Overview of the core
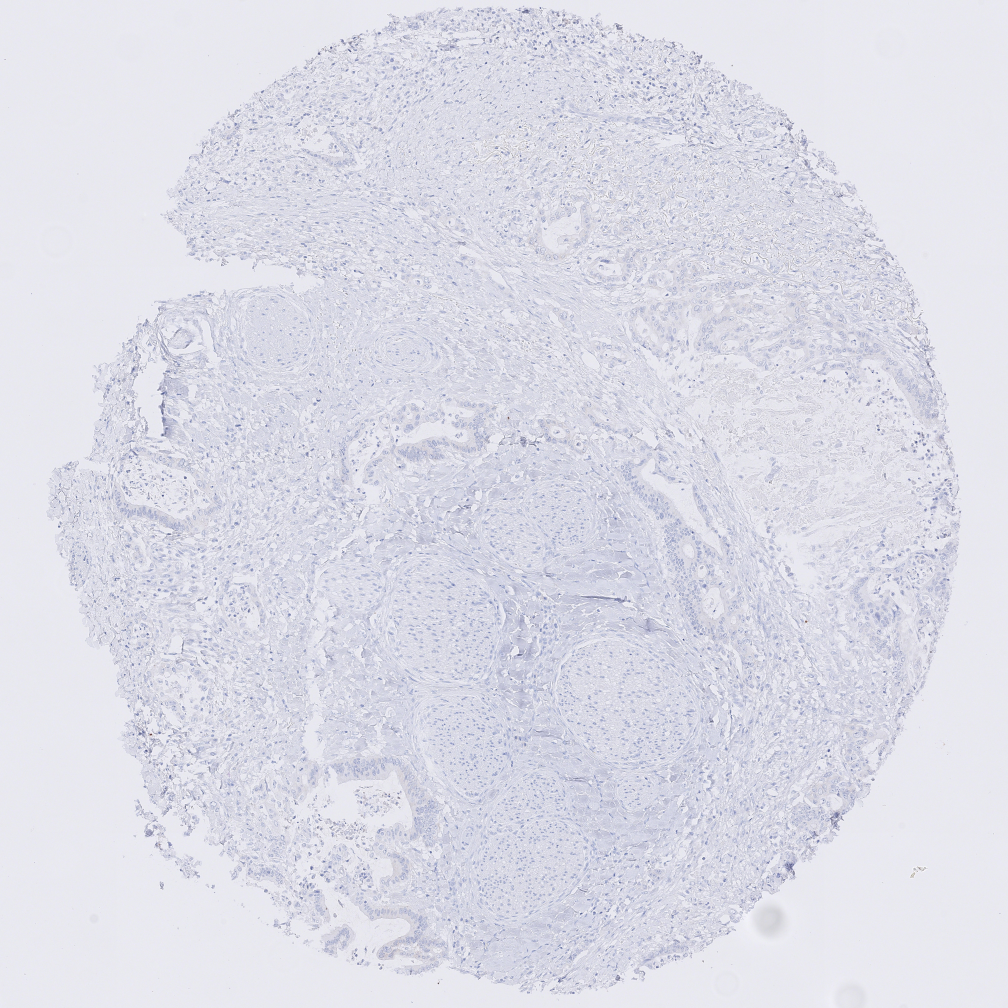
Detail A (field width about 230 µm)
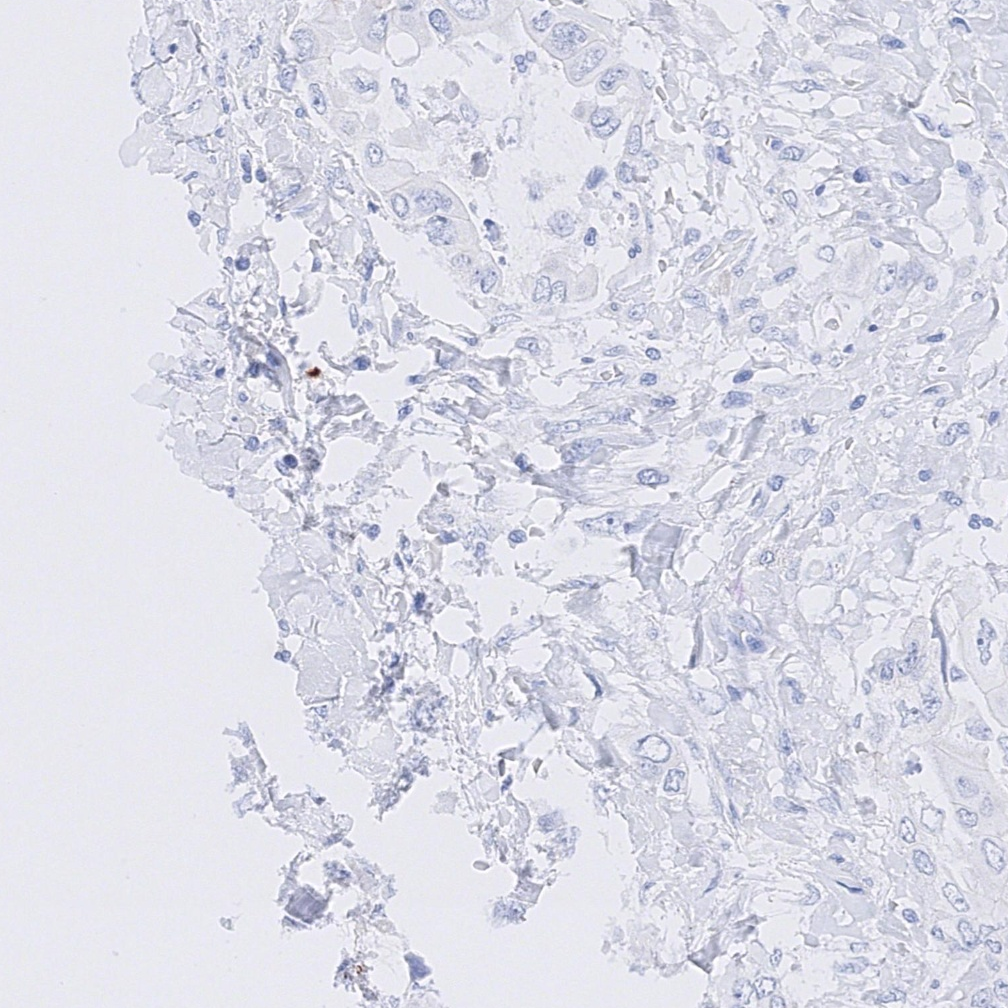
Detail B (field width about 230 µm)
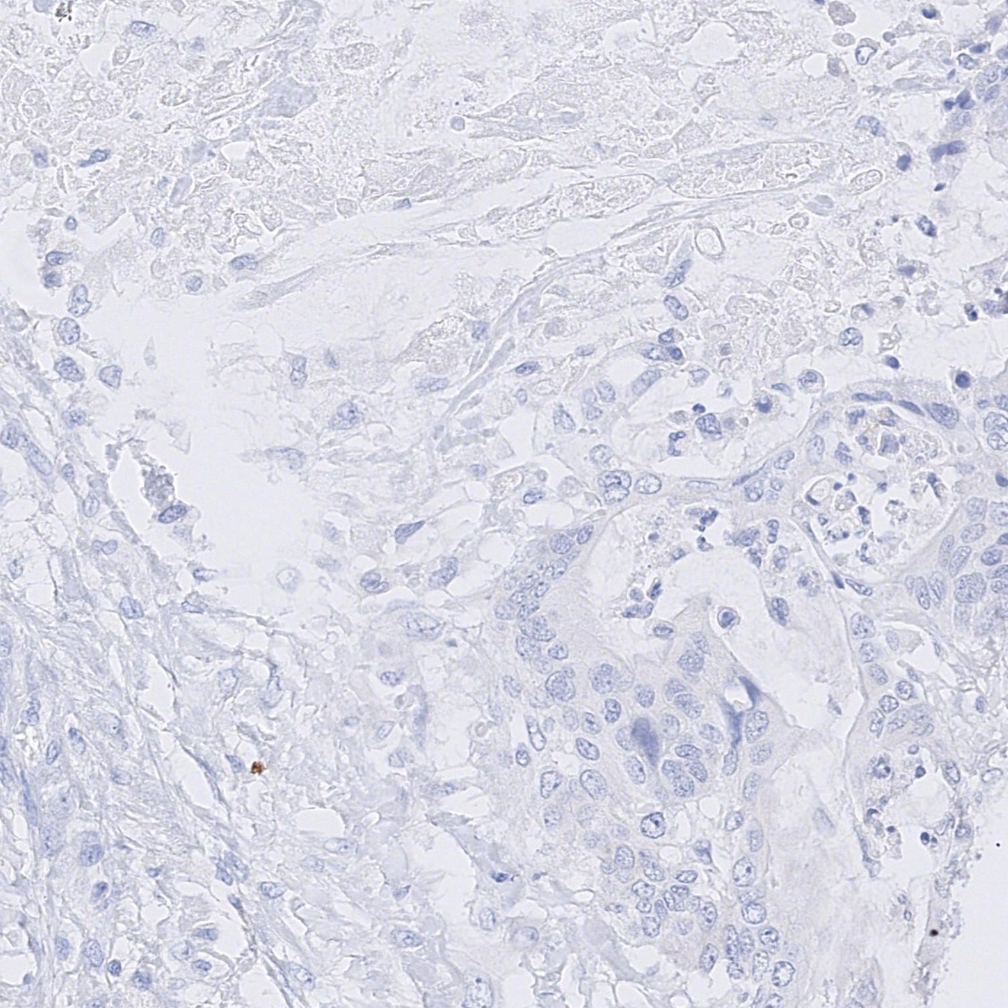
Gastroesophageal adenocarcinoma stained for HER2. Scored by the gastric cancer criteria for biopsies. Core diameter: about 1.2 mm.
{"her2_status": "negative"}